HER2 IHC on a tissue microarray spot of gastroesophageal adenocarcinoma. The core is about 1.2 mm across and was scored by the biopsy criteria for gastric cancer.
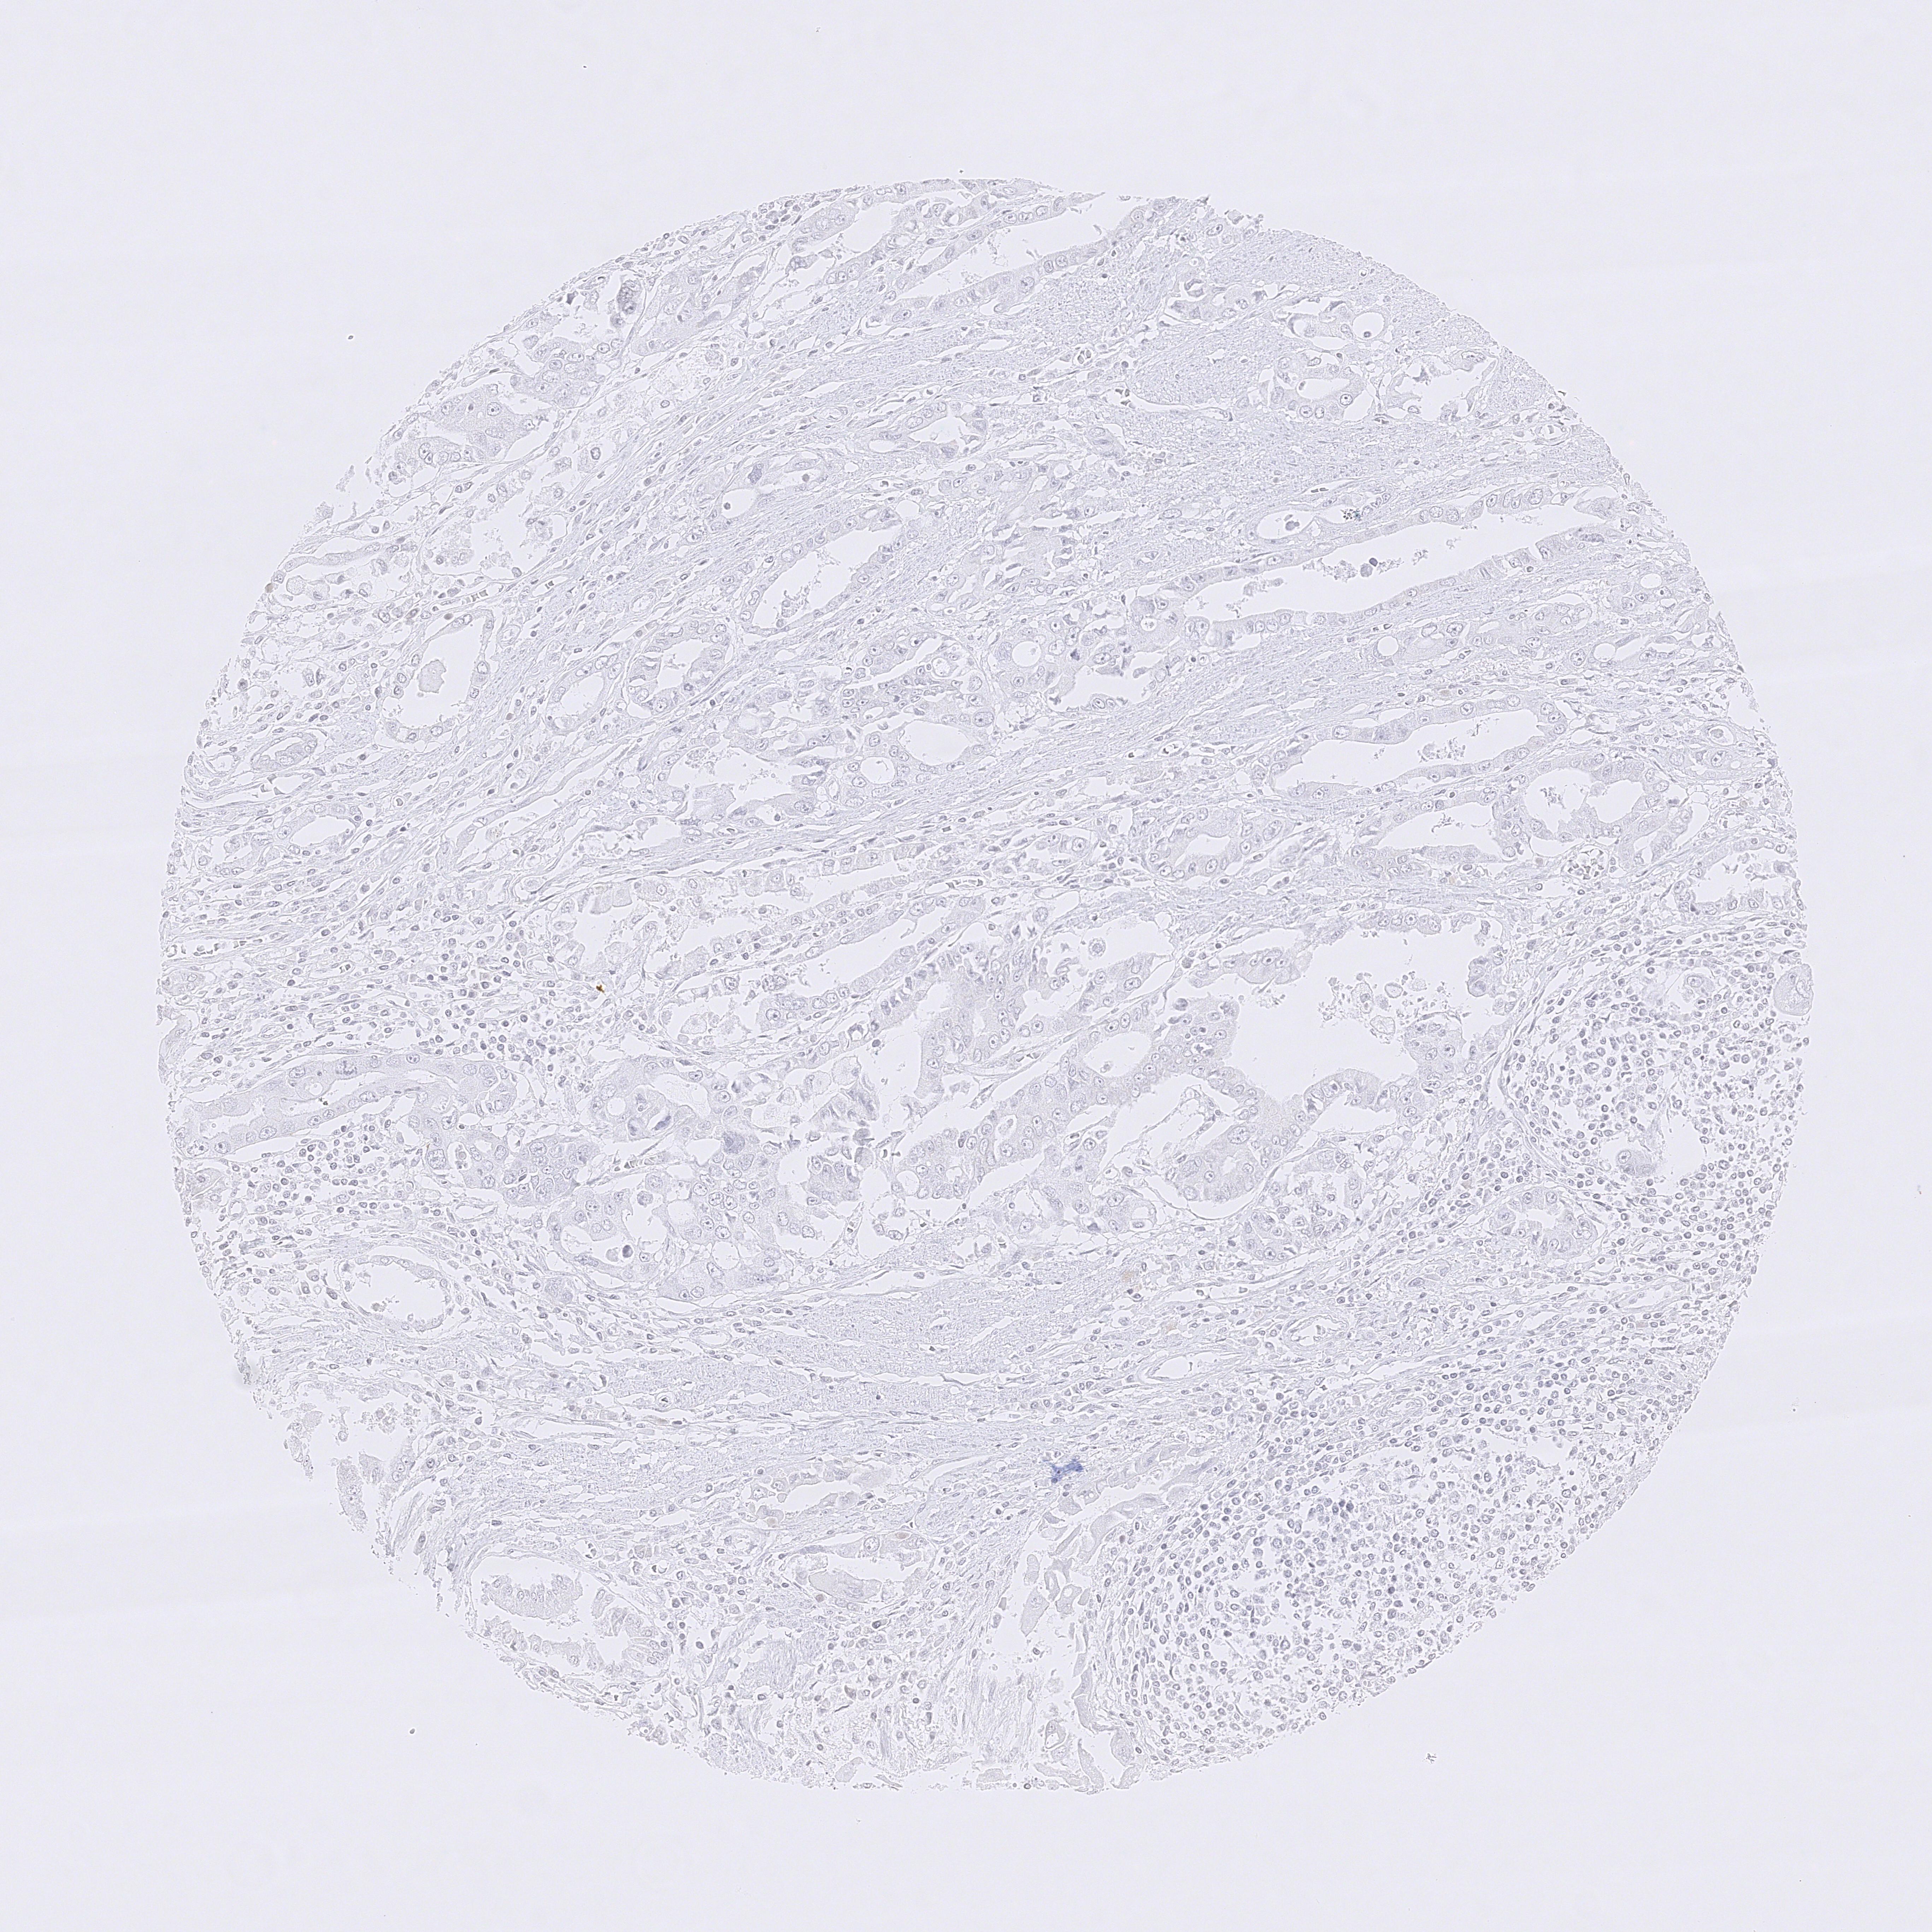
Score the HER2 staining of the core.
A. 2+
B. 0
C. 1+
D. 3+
B. 0